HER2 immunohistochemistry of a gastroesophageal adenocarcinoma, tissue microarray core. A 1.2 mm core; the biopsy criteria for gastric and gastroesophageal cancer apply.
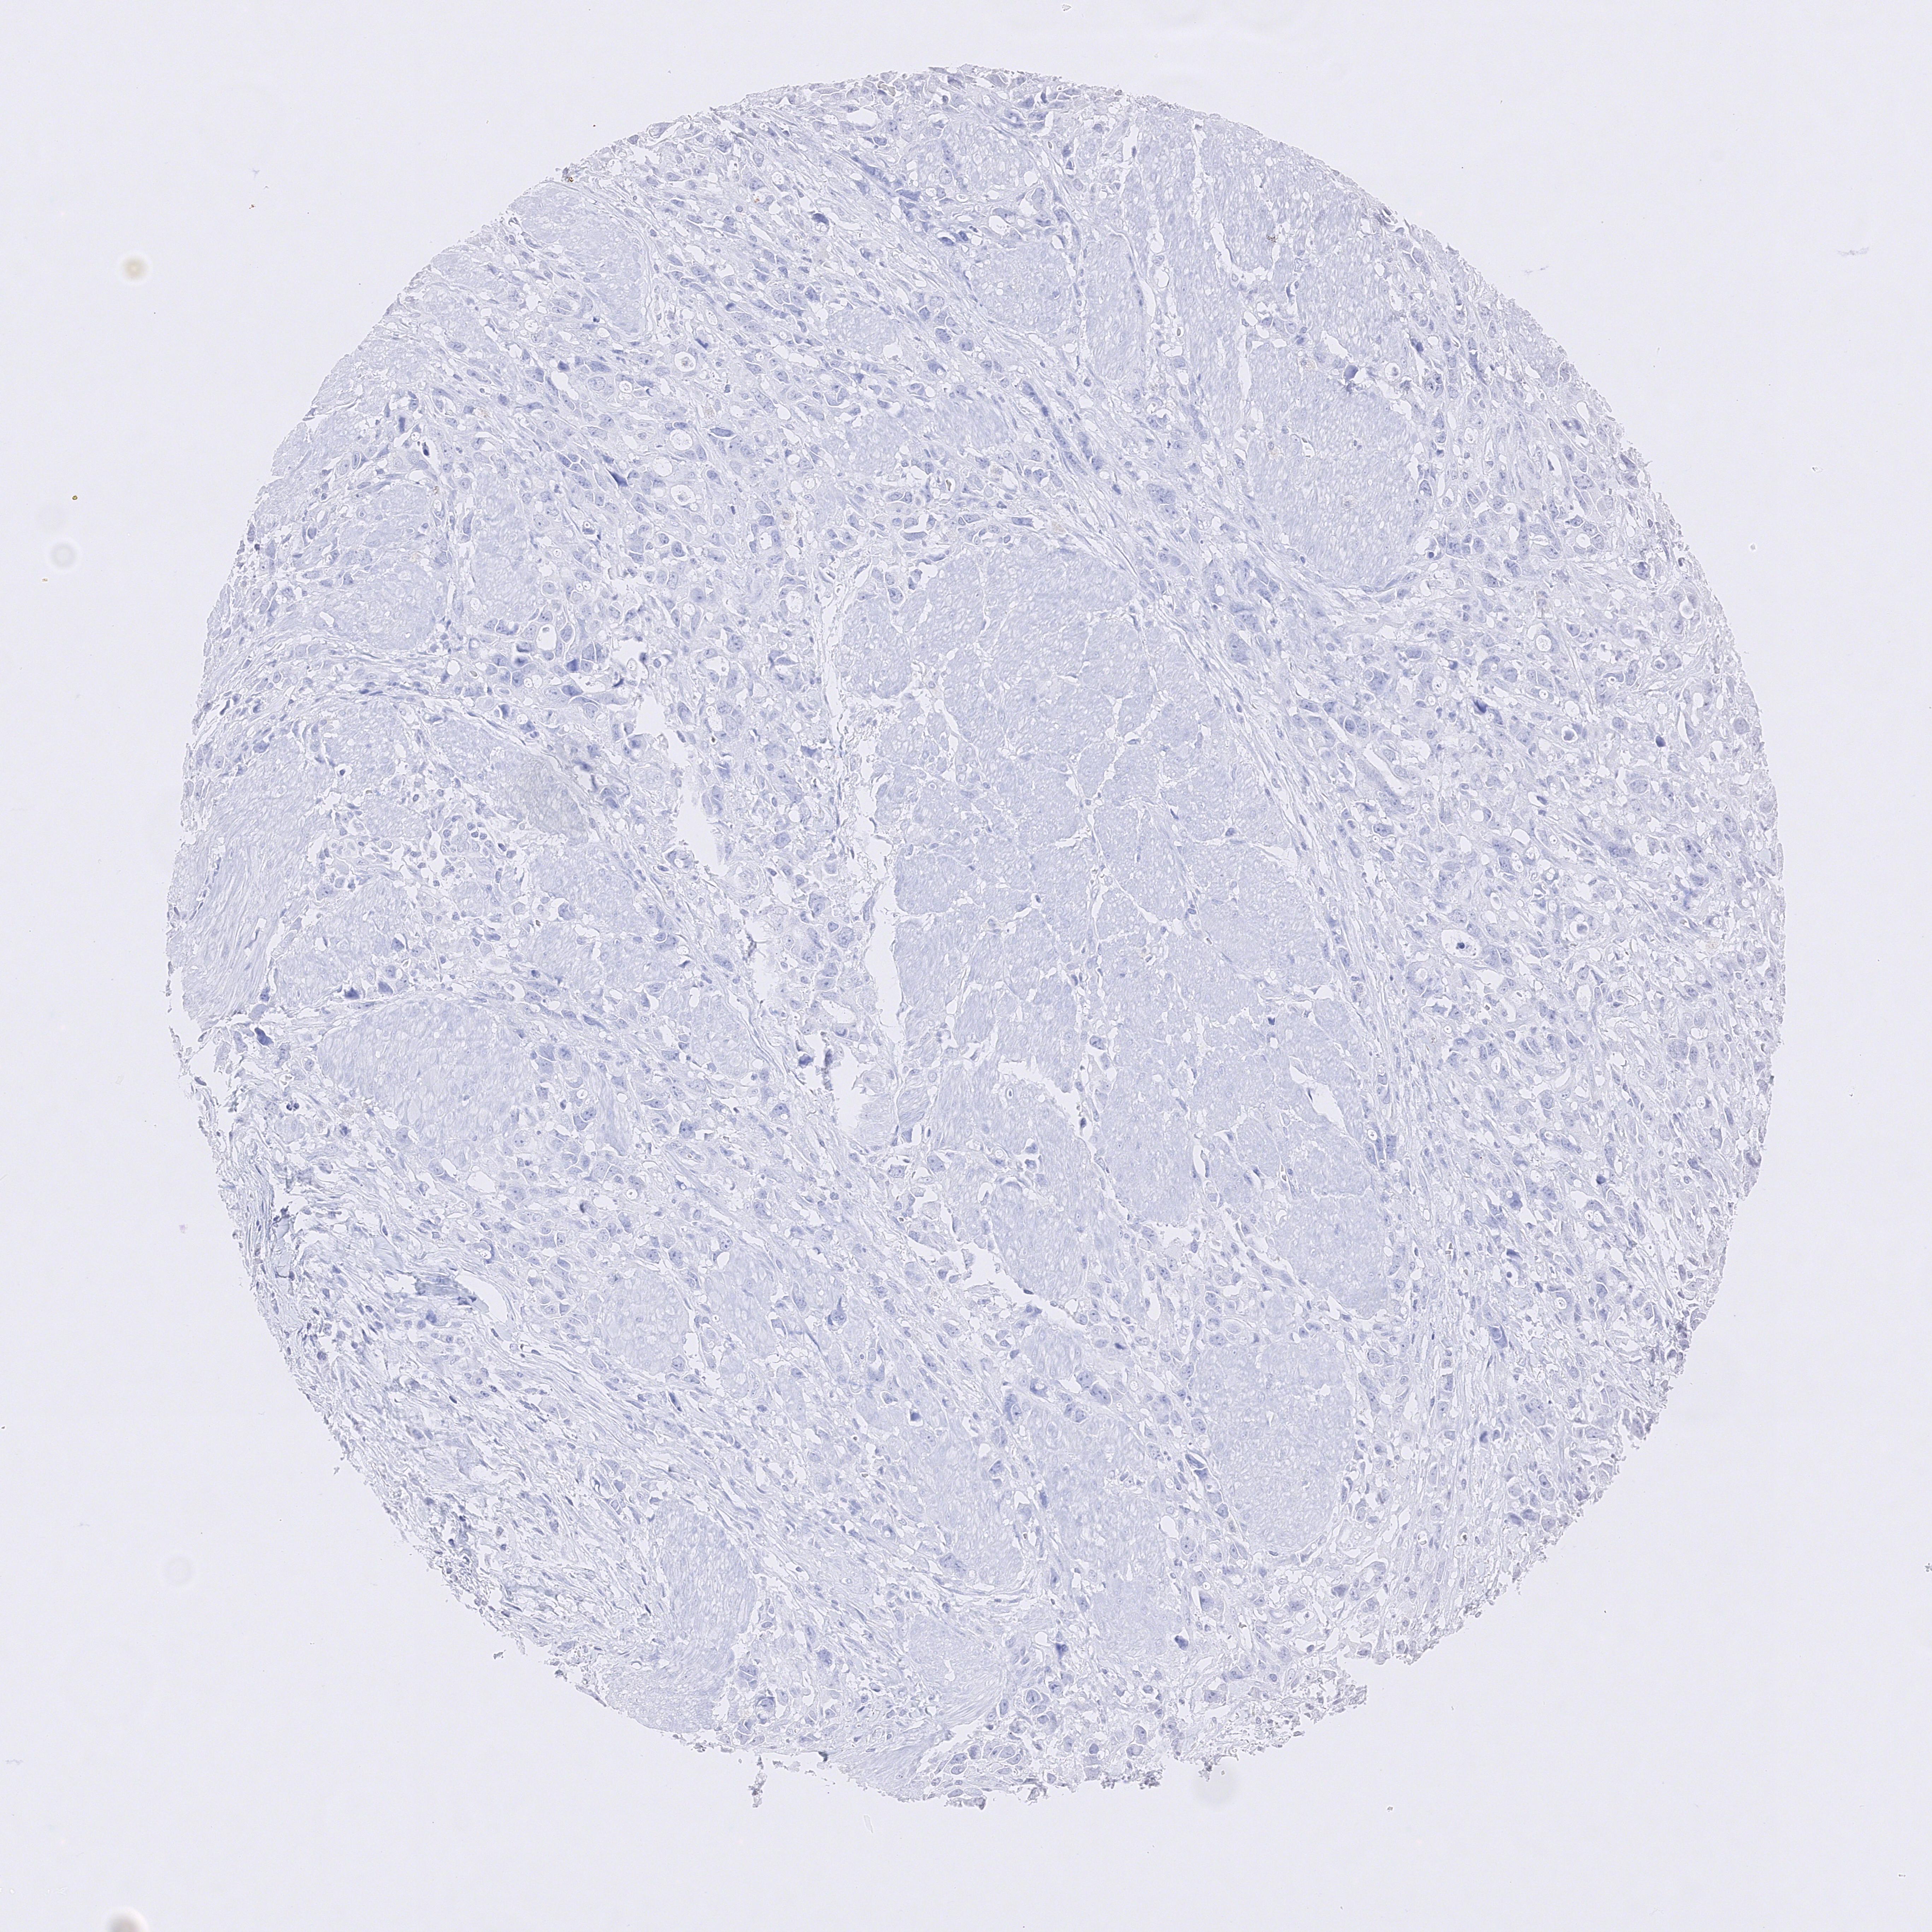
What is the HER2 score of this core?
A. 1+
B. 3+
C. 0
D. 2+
C. 0